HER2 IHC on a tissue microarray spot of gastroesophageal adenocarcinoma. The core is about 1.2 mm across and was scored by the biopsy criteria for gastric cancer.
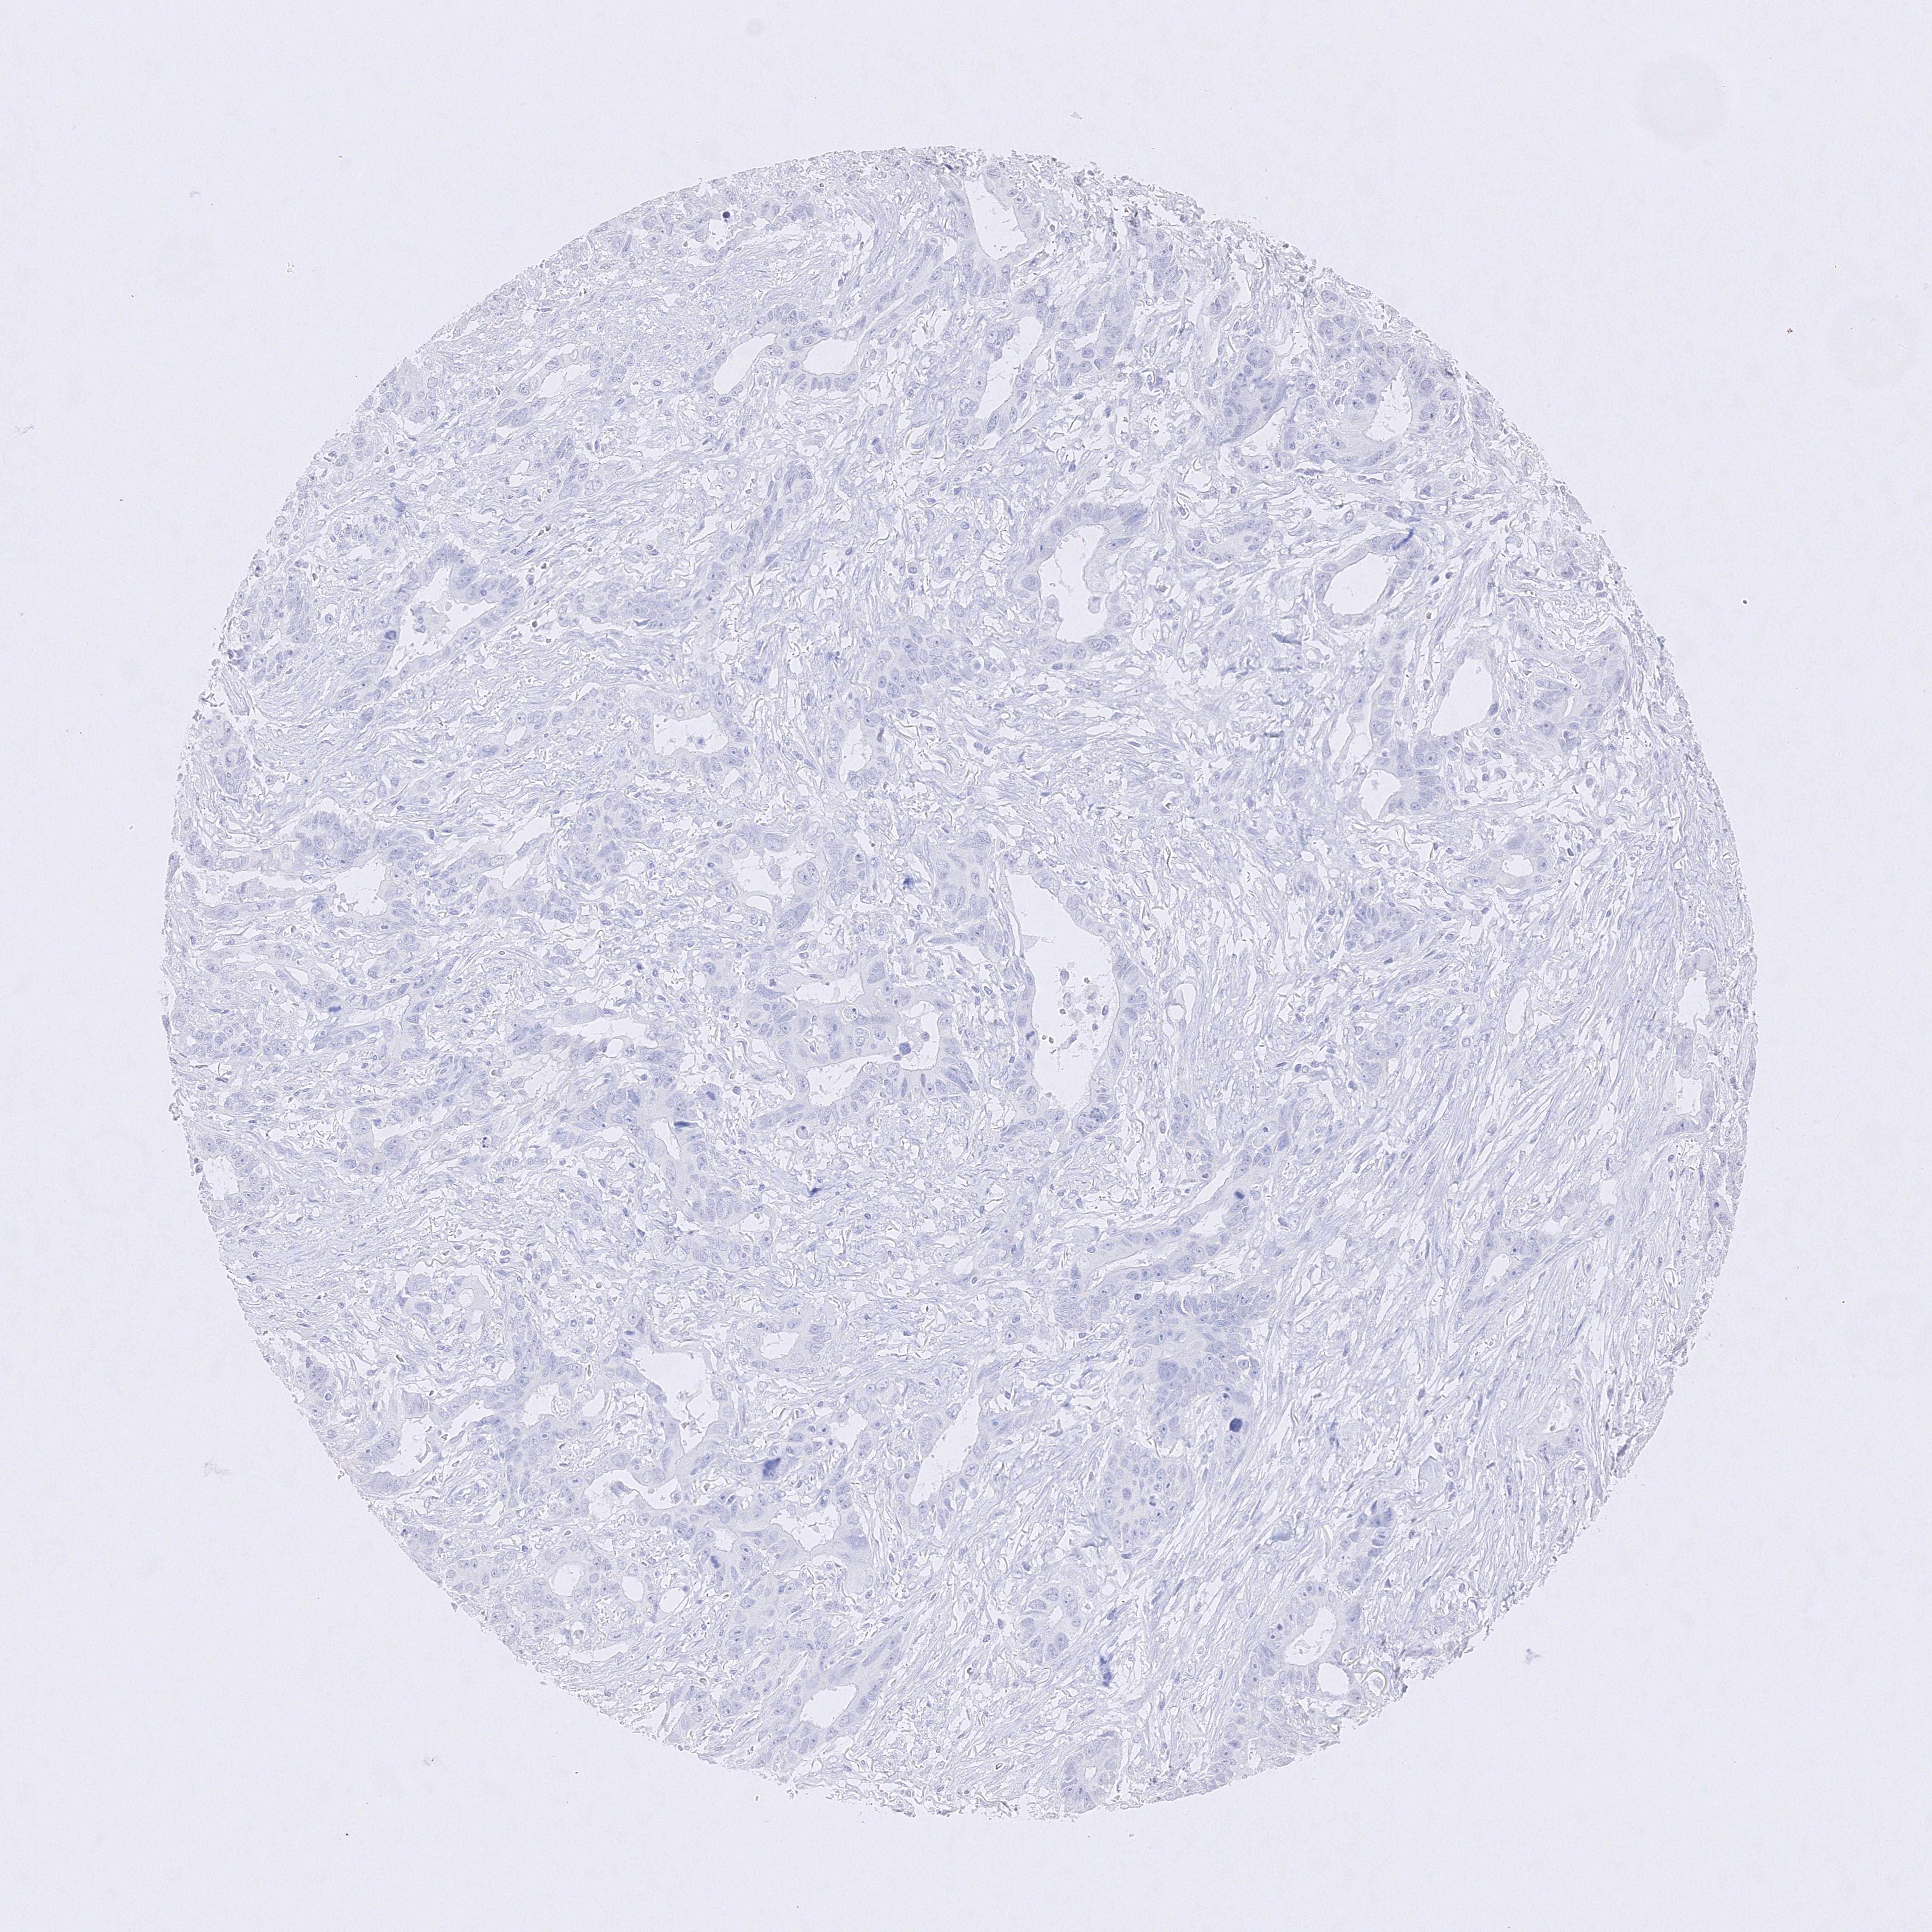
Negative for HER2 by immunohistochemistry (score 0).